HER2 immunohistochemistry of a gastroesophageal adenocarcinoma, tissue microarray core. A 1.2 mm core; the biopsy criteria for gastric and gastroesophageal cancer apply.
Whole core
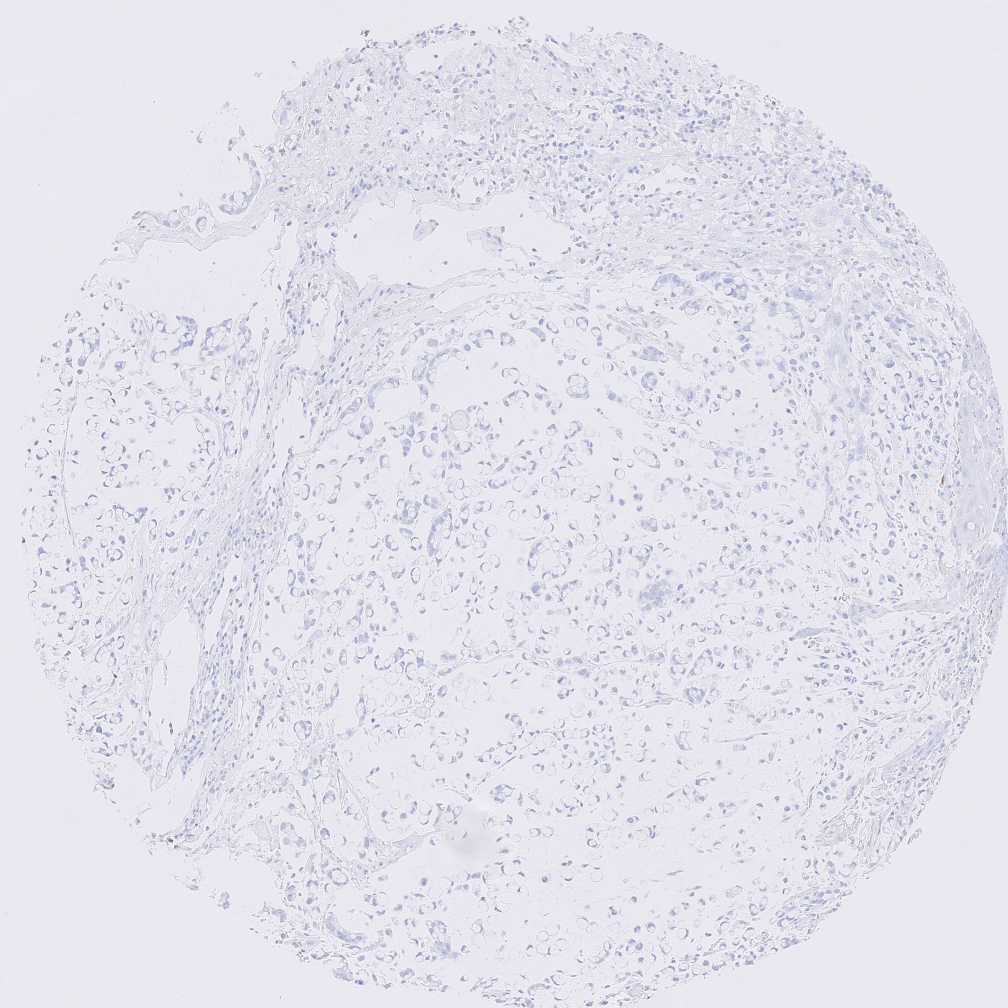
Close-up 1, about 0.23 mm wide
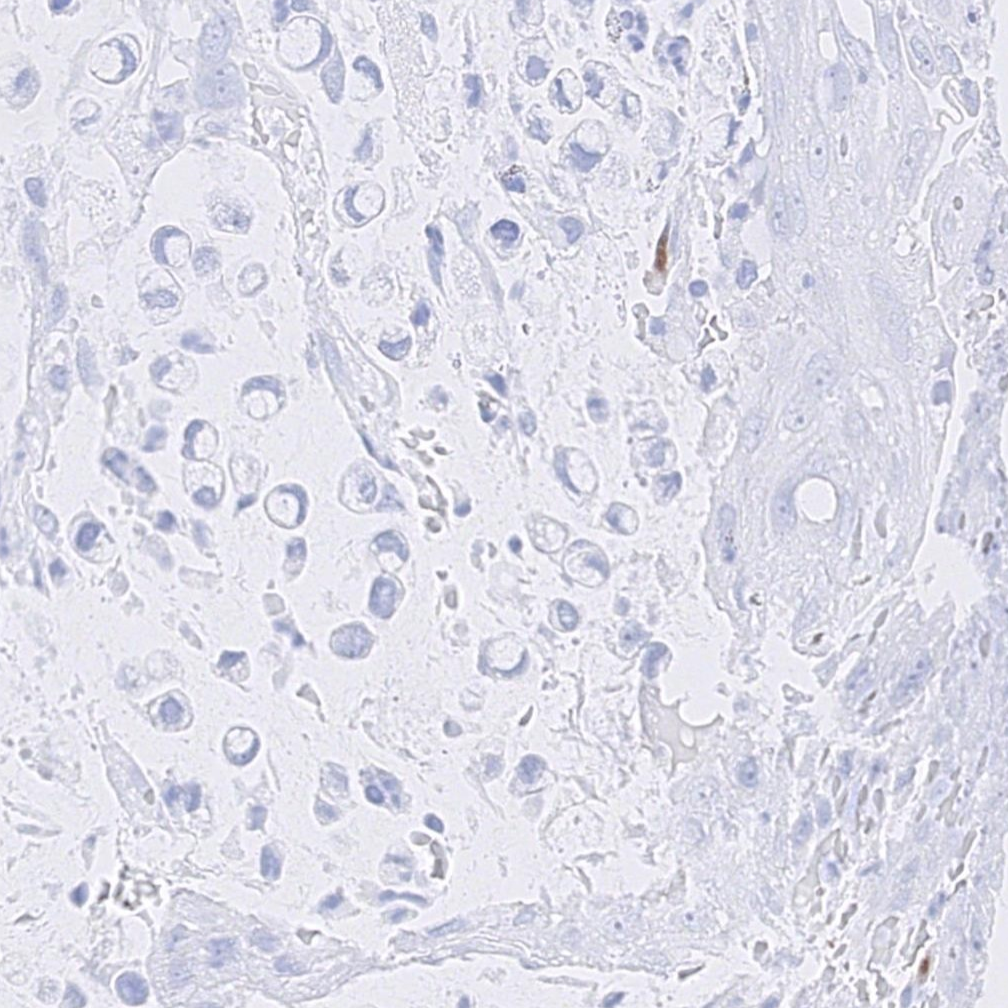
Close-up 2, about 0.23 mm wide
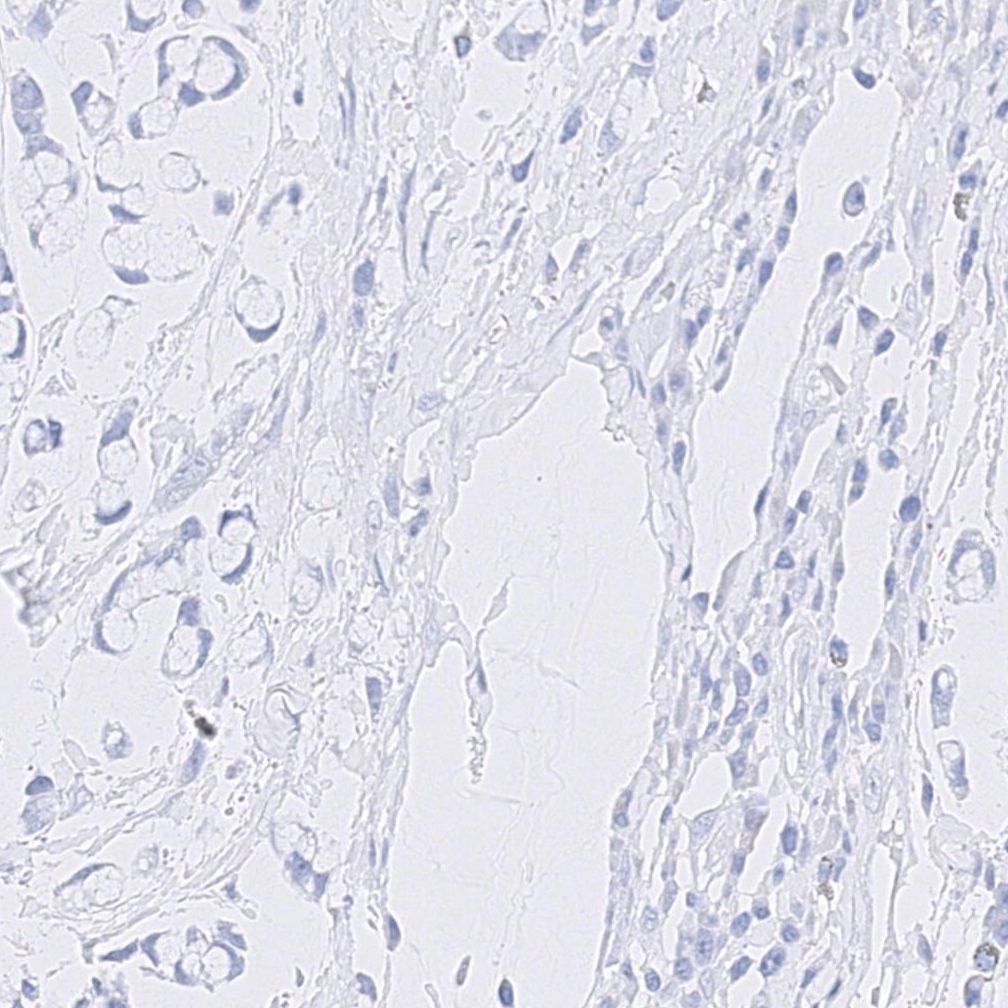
HER2 IHC score: 0
Interpretation: negative